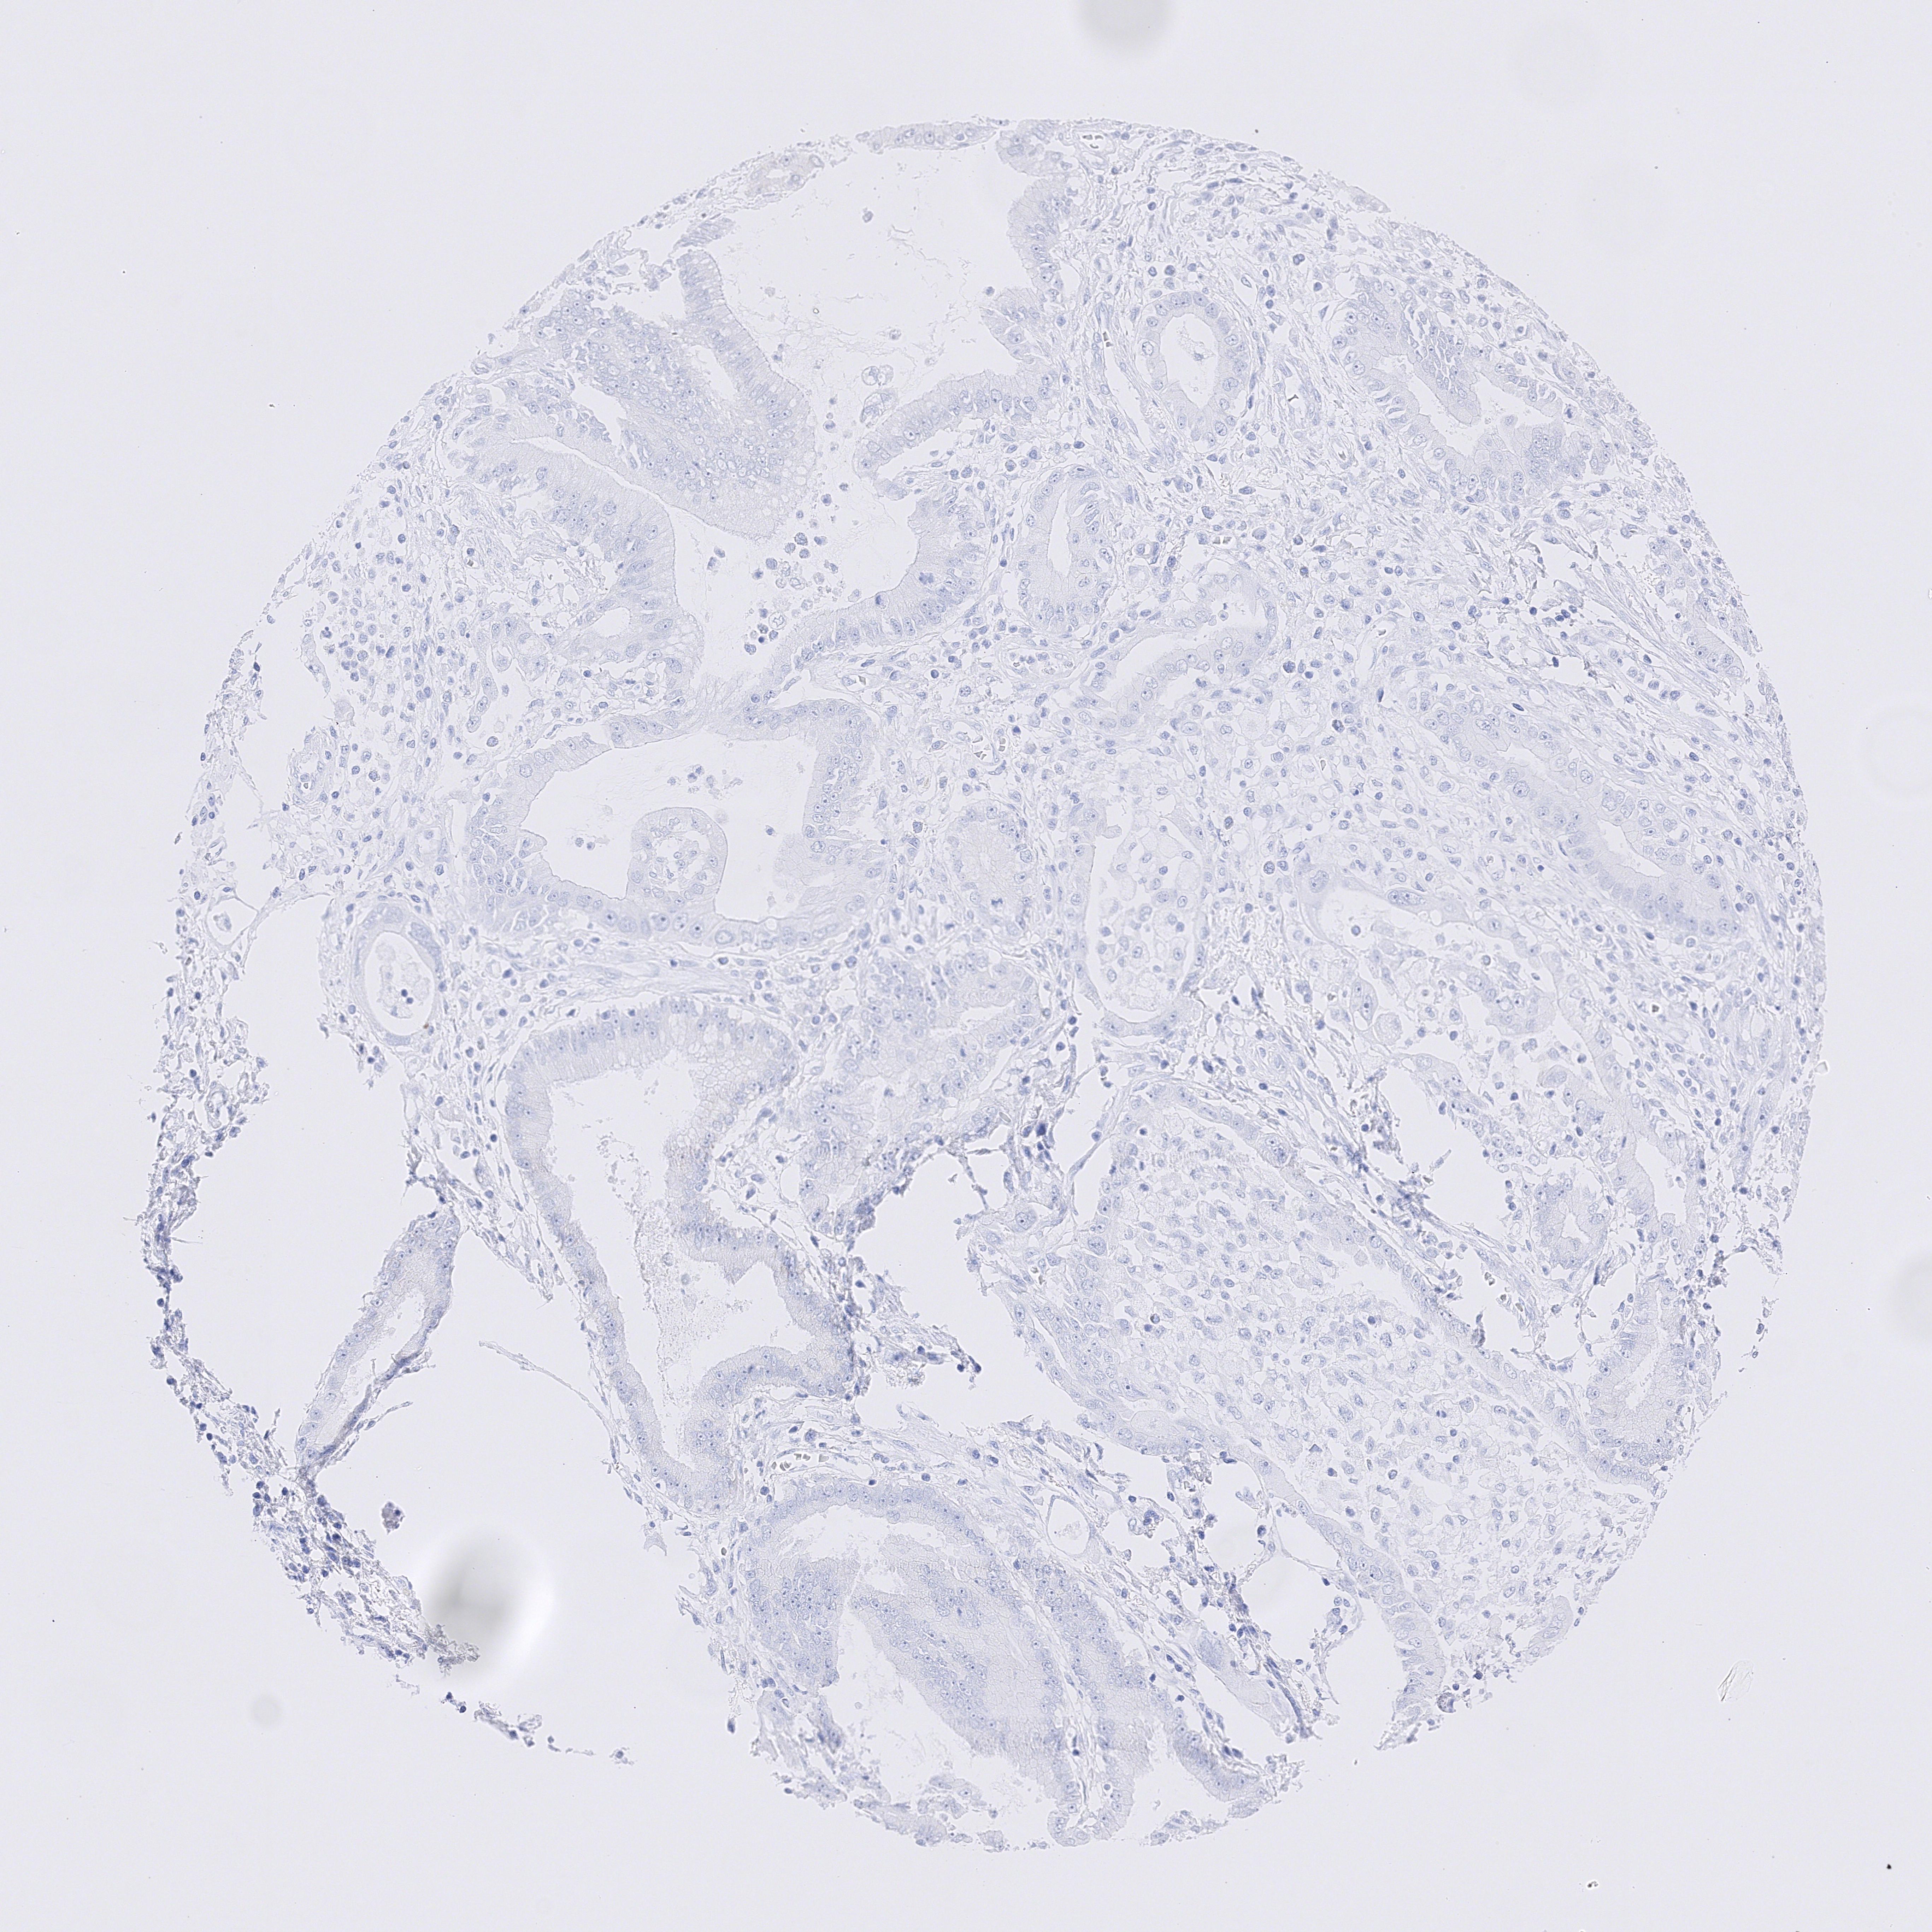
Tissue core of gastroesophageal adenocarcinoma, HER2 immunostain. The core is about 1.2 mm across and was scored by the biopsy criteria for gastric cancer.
Negative for HER2 by immunohistochemistry (score 0).